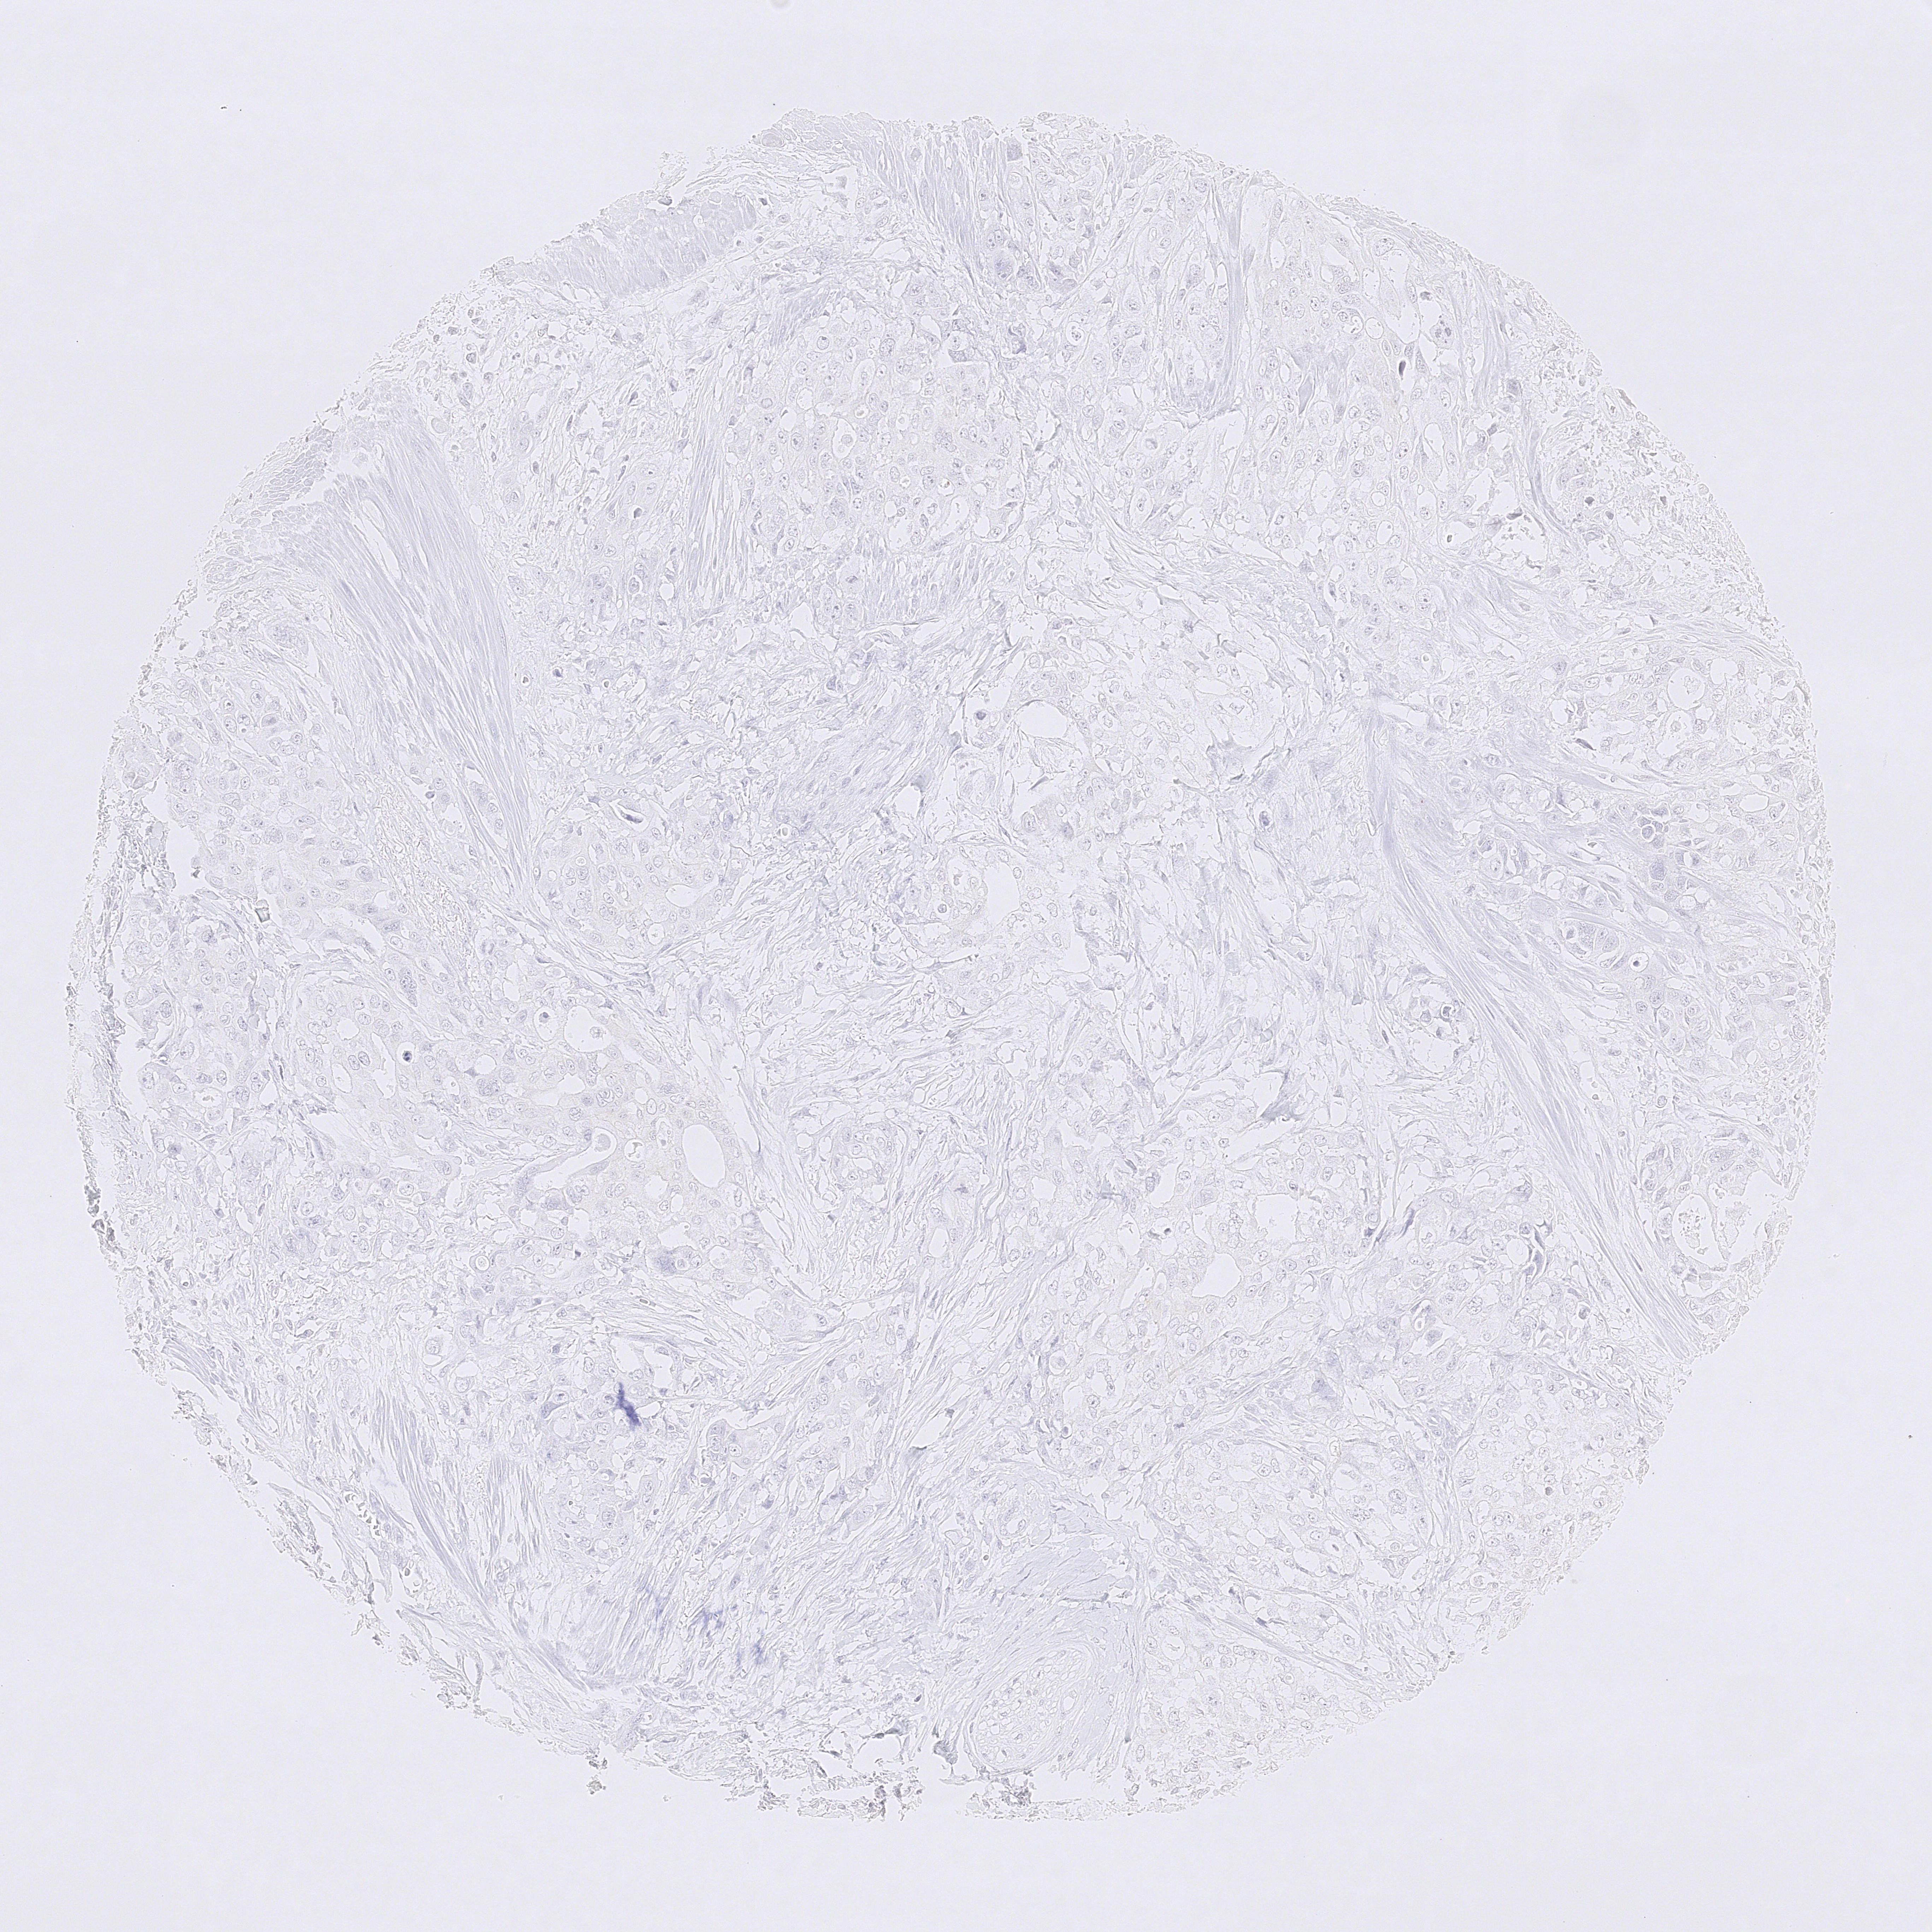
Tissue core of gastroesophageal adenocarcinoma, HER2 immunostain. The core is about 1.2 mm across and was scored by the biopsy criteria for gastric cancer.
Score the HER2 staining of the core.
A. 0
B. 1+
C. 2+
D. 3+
A. 0